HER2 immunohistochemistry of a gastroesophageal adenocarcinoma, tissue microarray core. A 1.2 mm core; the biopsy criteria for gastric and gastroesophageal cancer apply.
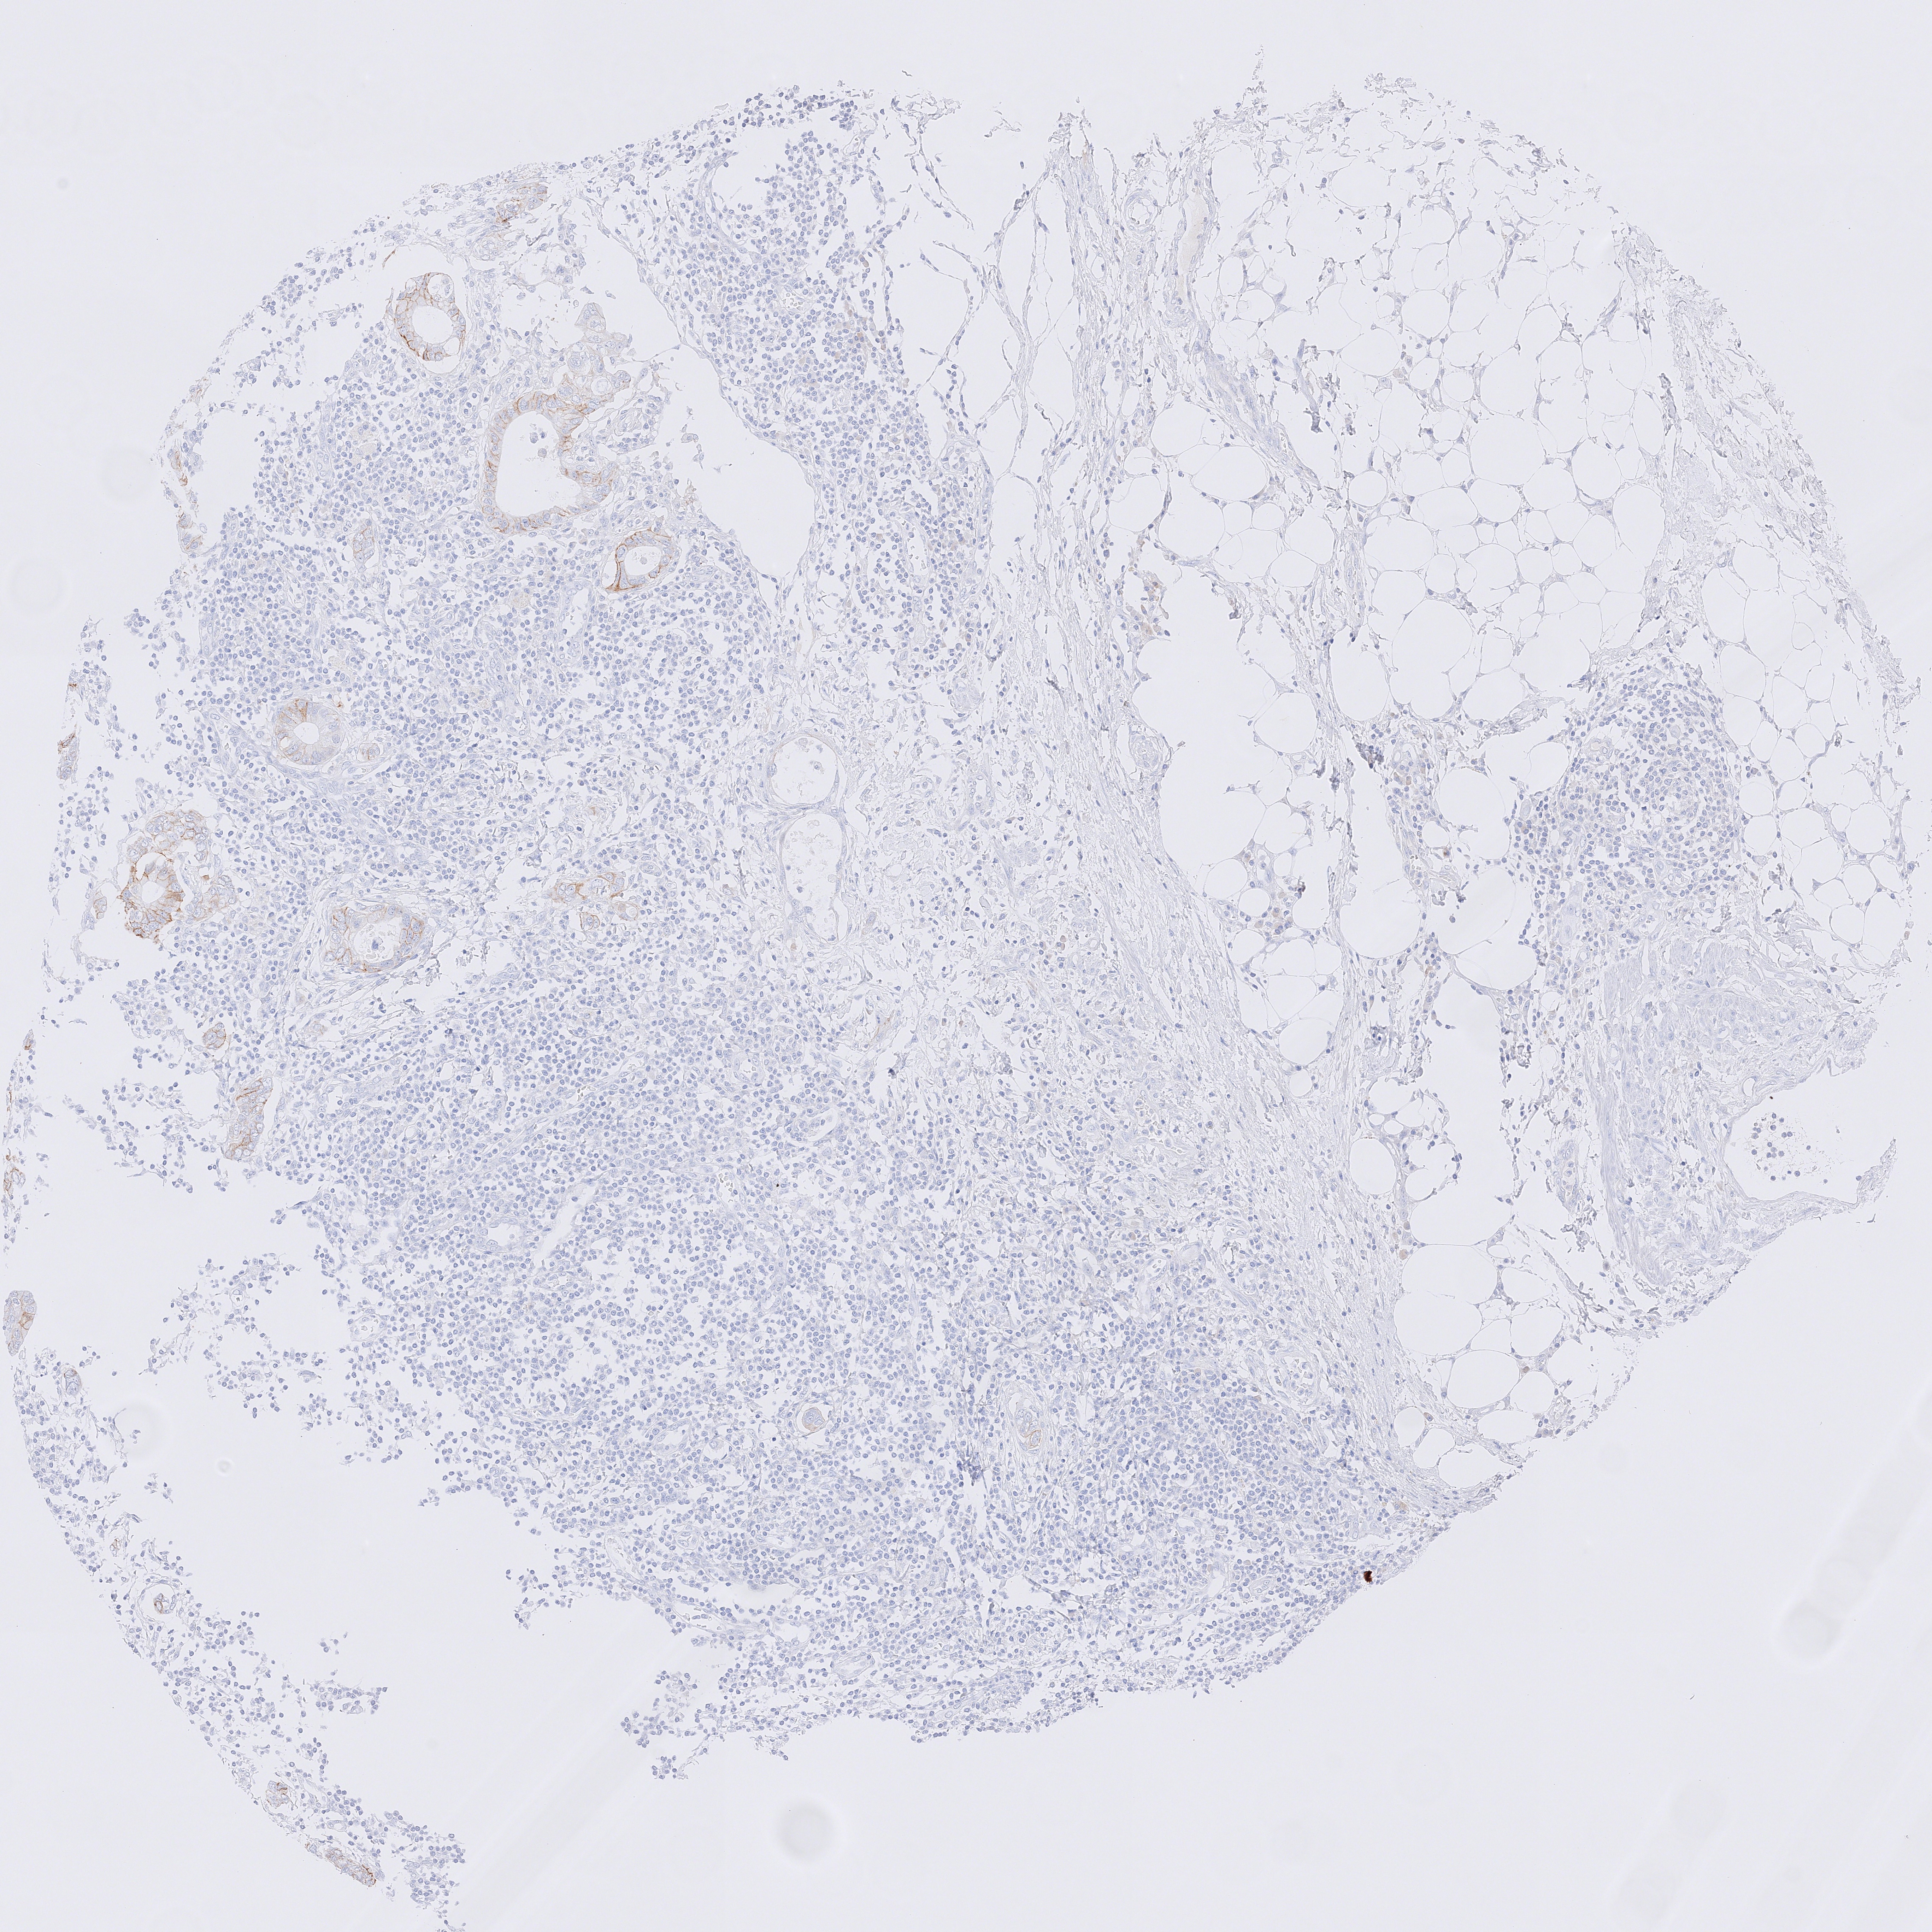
This core's HER2 status is negative.